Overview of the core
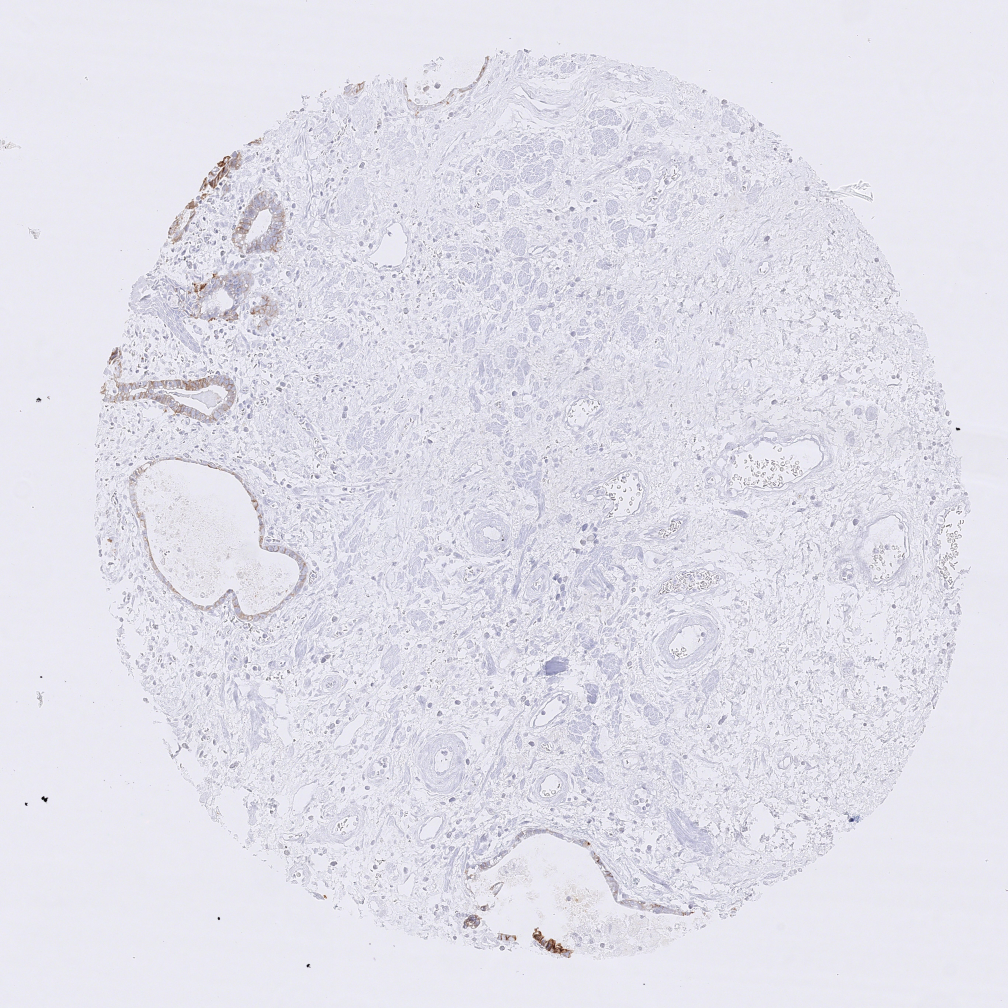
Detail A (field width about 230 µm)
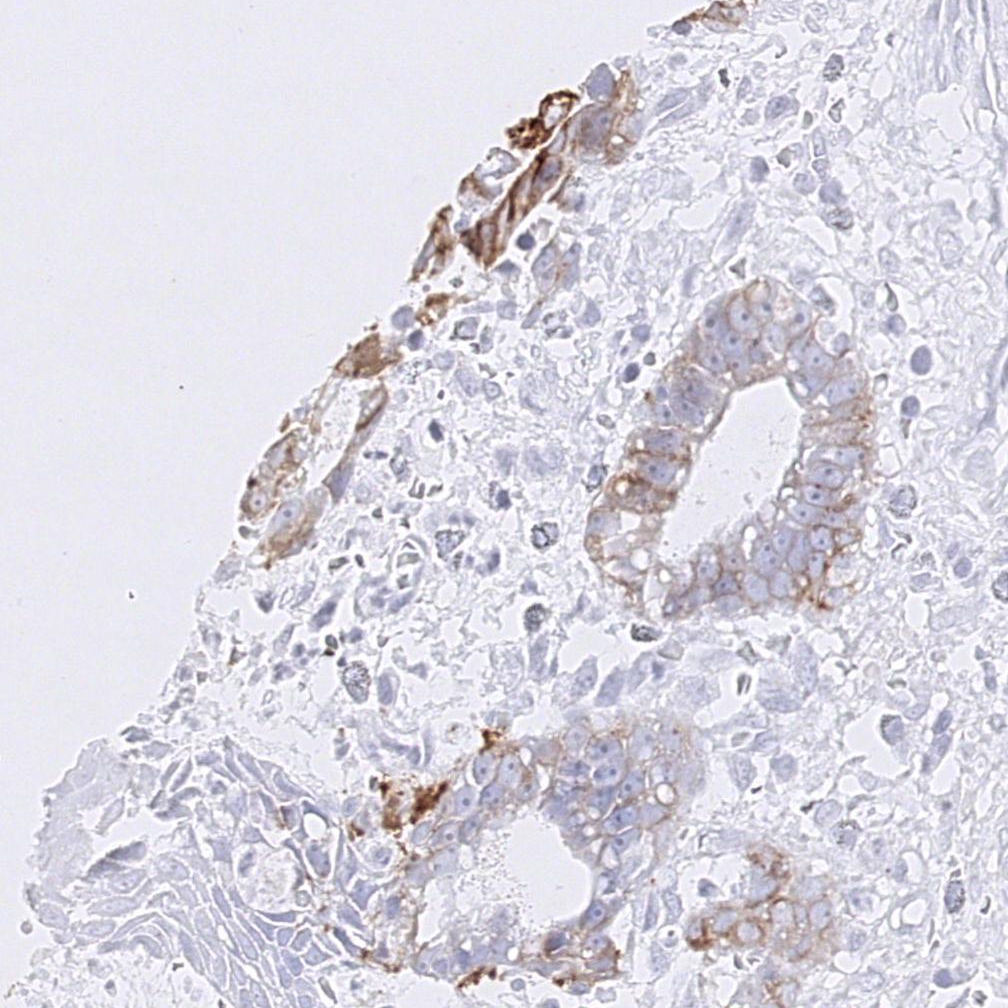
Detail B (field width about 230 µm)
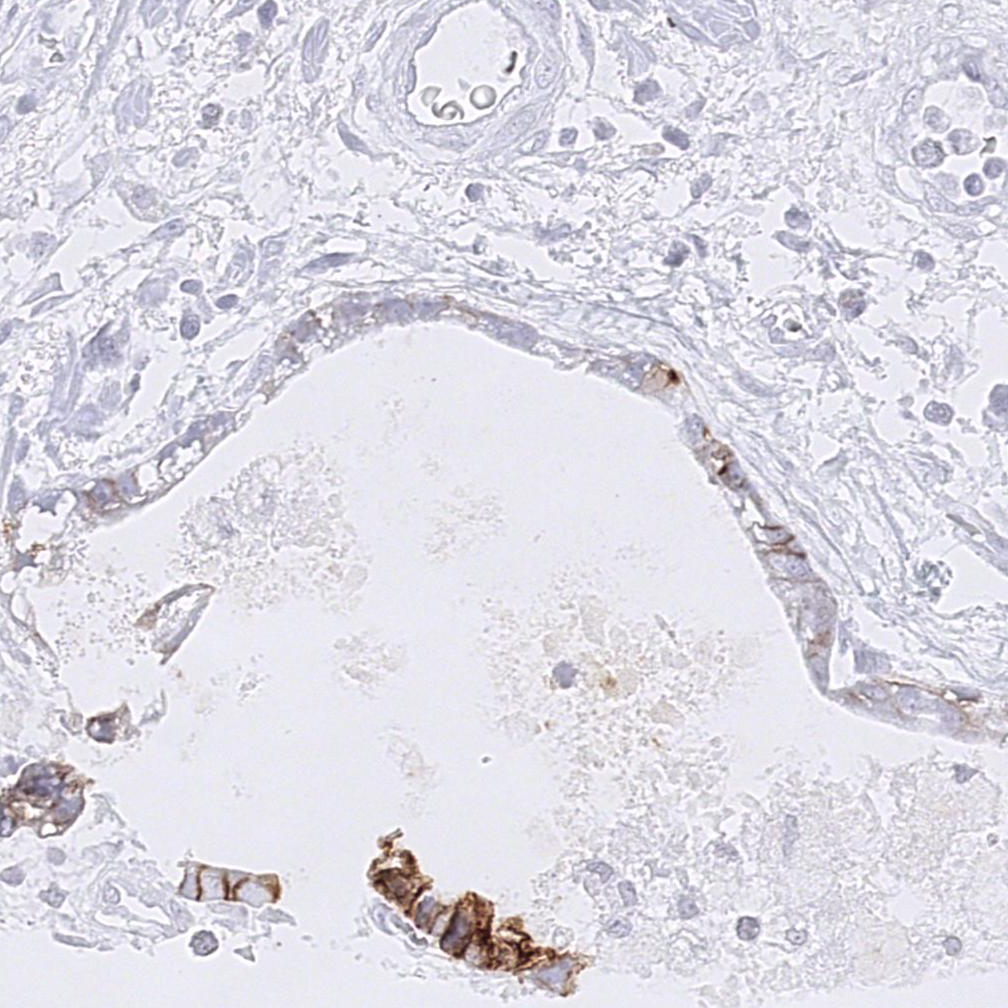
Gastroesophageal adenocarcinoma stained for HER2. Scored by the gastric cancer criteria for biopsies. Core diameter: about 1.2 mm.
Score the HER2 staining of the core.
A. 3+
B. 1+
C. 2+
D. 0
B. 1+